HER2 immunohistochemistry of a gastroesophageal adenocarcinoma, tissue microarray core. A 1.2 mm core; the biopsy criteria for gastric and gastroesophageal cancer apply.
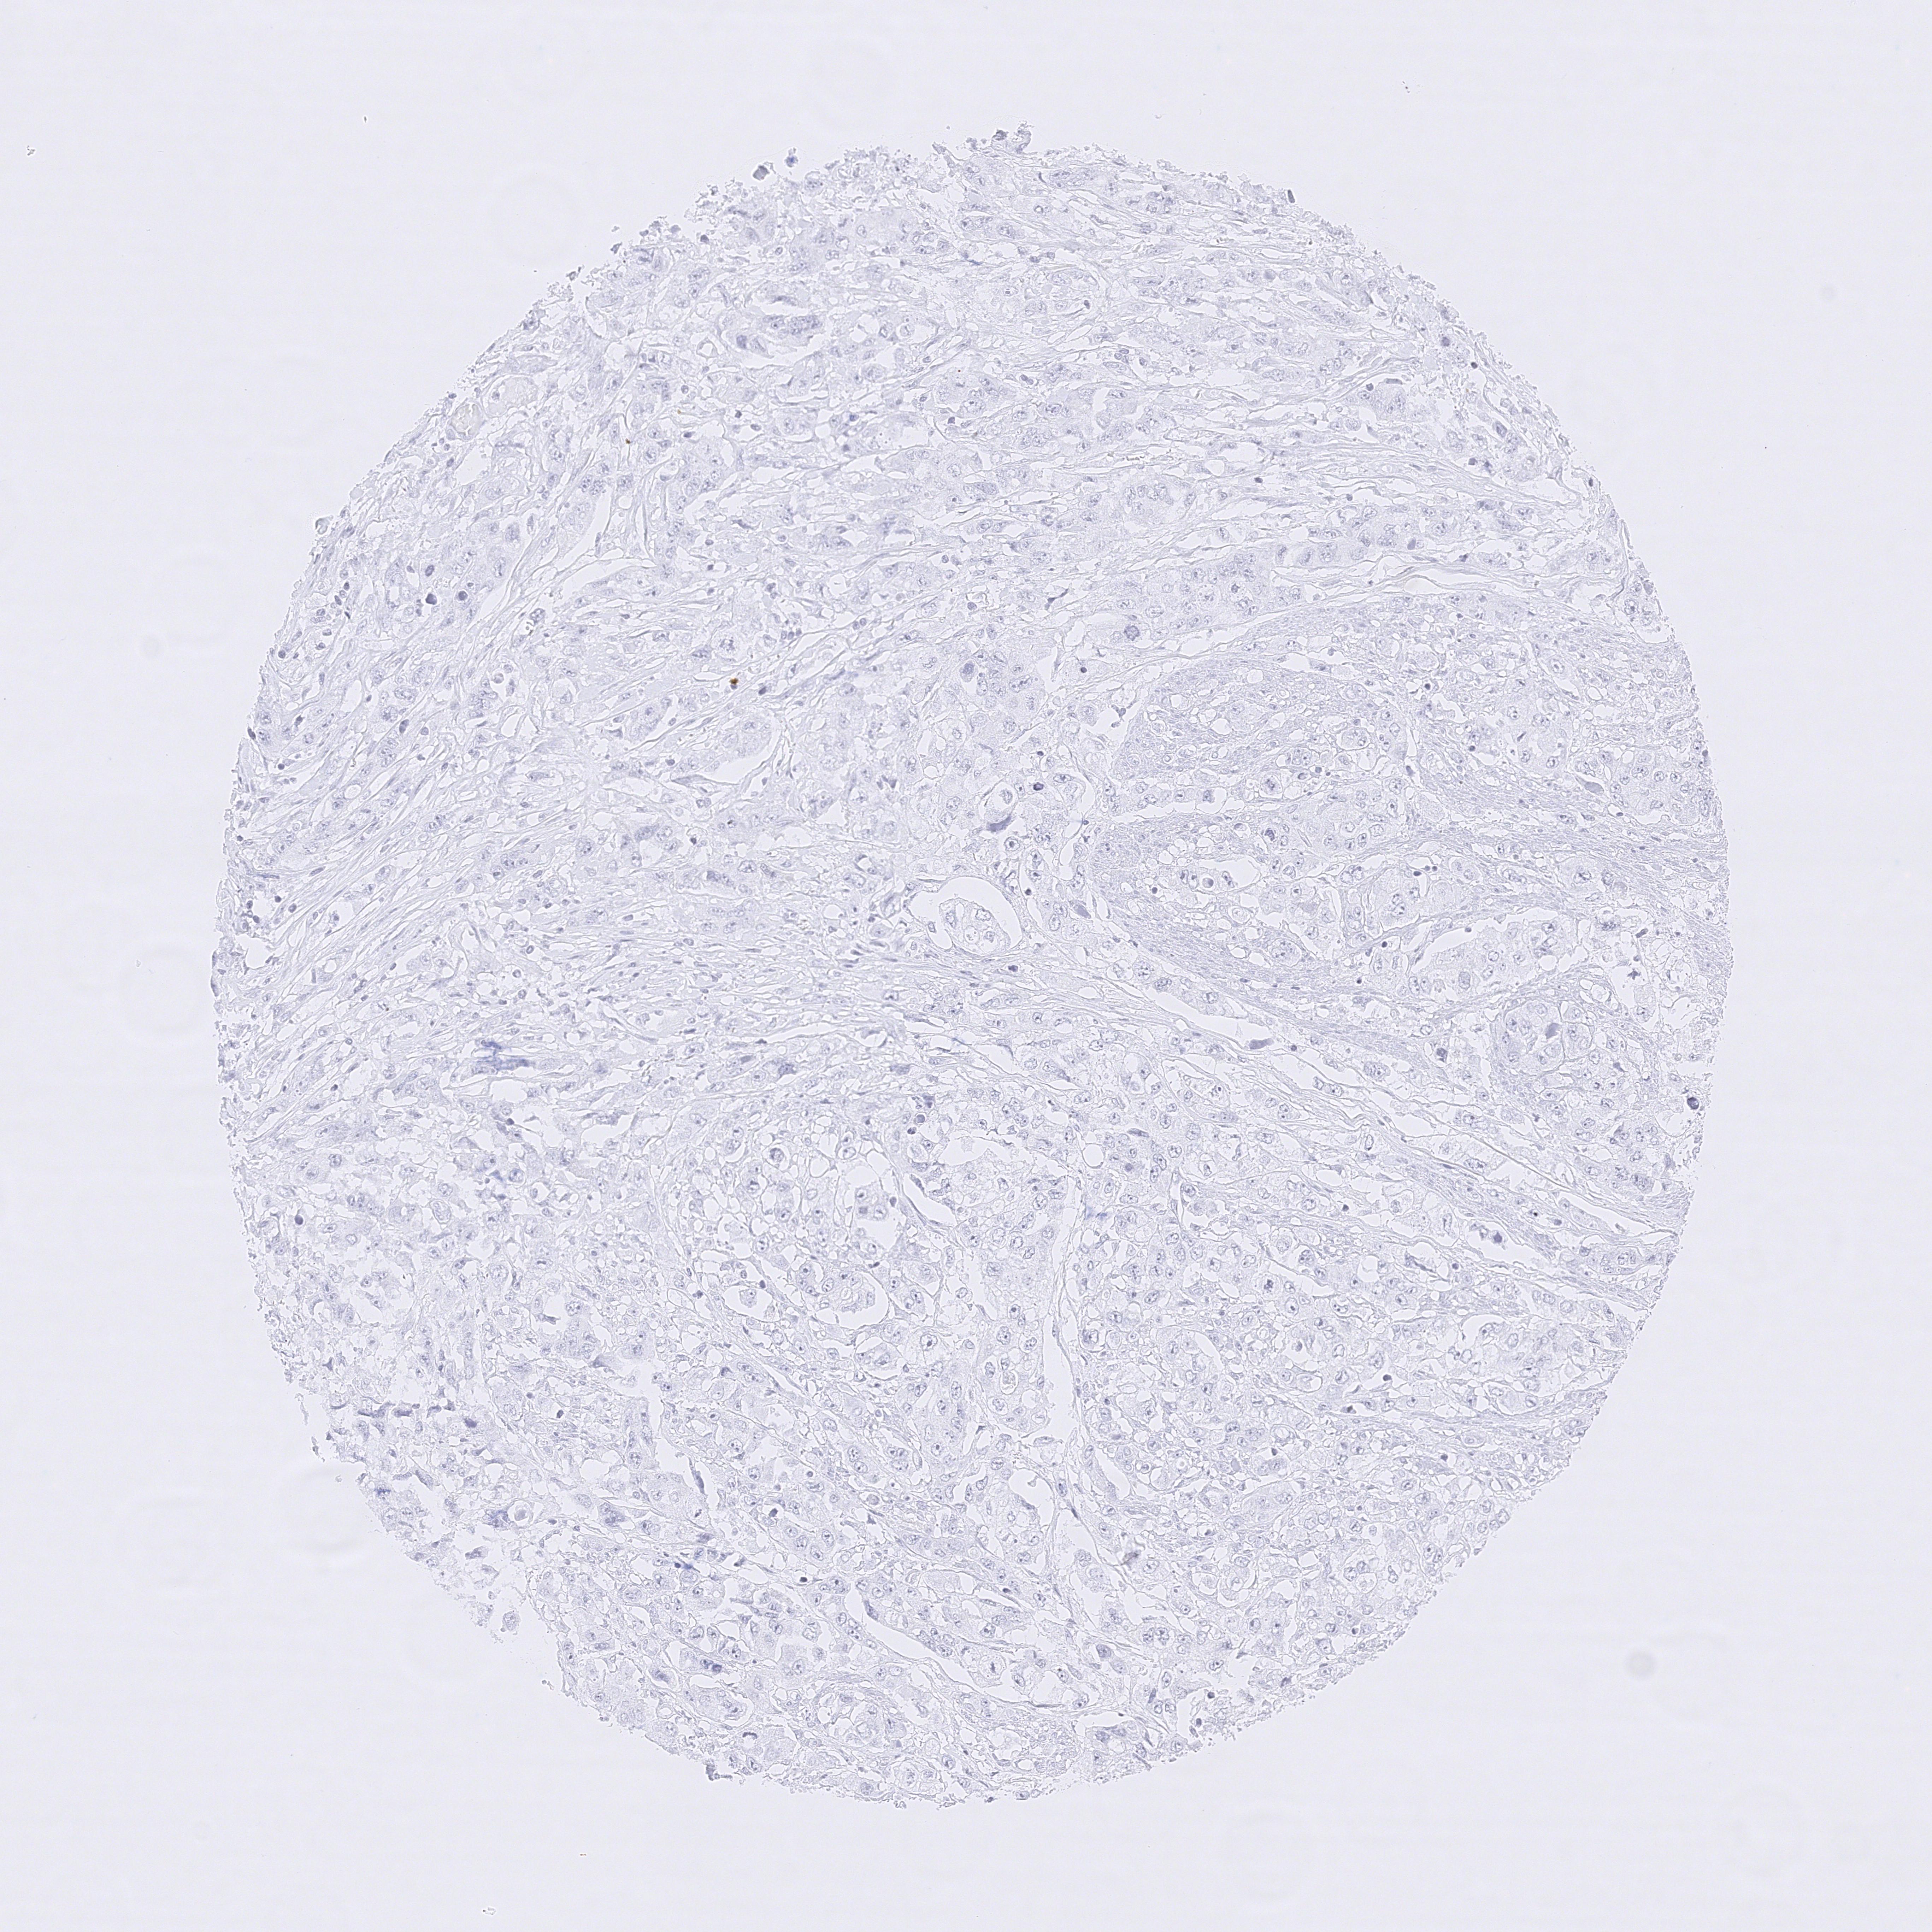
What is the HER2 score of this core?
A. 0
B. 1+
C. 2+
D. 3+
A. 0